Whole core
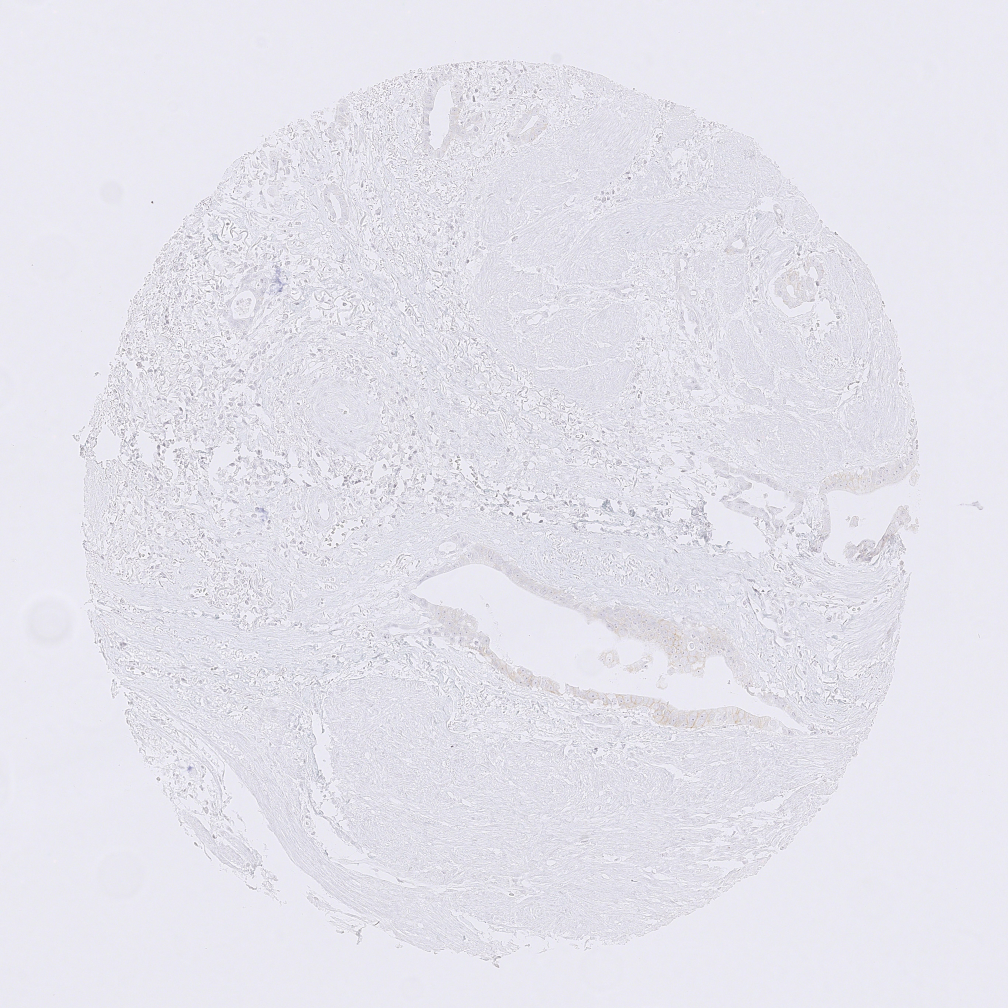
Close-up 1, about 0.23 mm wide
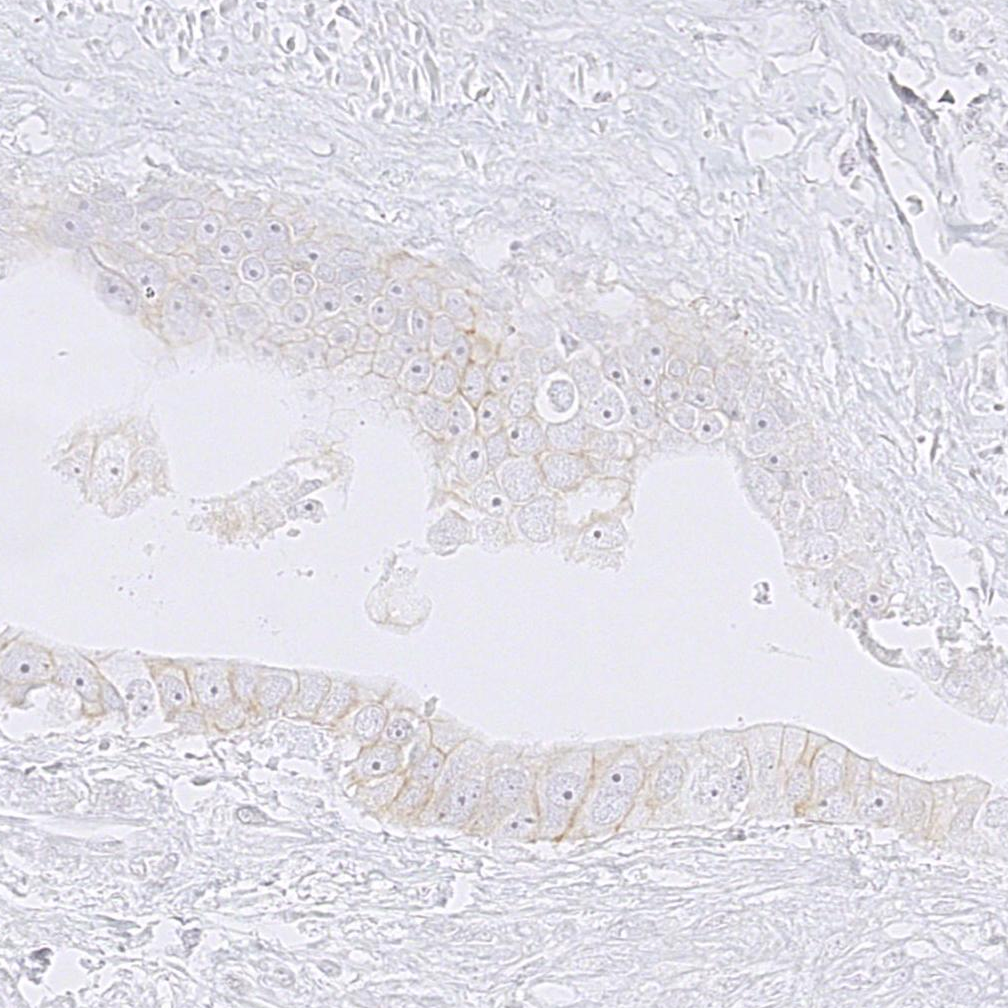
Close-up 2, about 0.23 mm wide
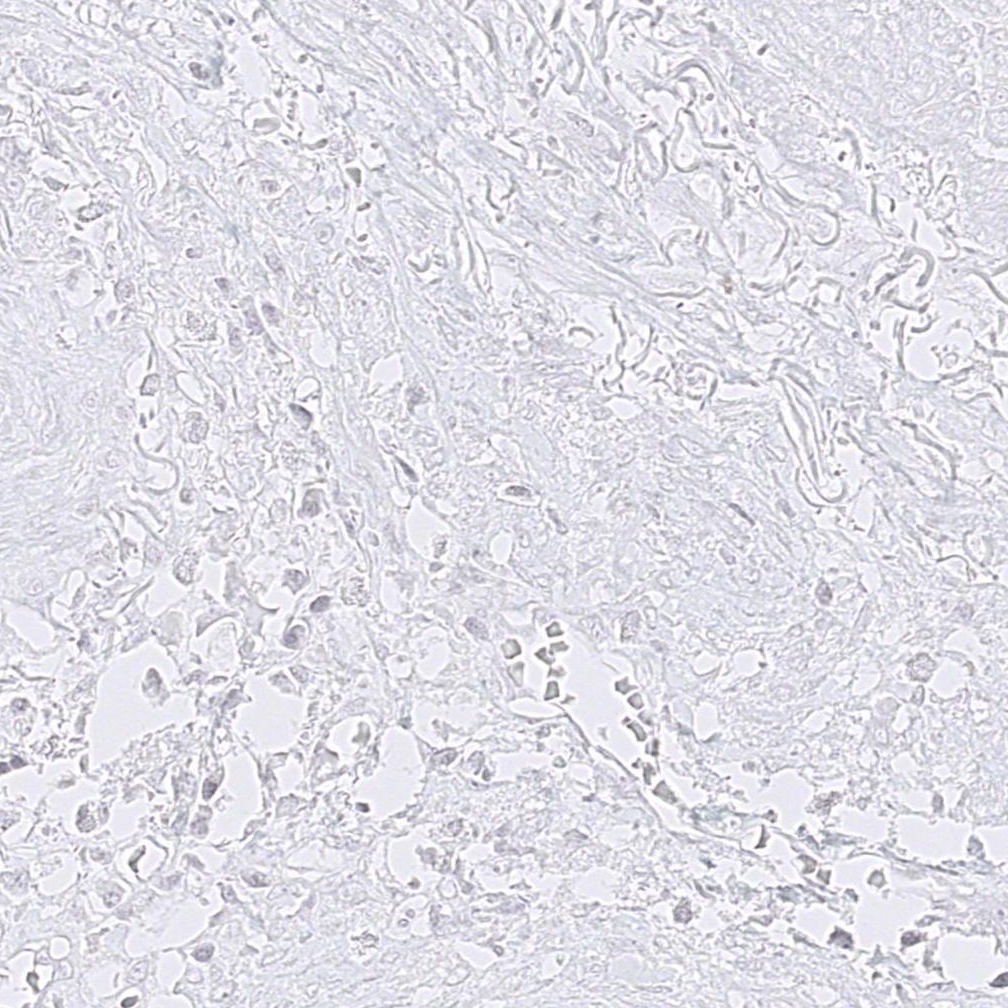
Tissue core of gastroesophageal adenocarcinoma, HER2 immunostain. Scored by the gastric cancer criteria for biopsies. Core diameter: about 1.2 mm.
HER2 IHC score: 0
Interpretation: negative